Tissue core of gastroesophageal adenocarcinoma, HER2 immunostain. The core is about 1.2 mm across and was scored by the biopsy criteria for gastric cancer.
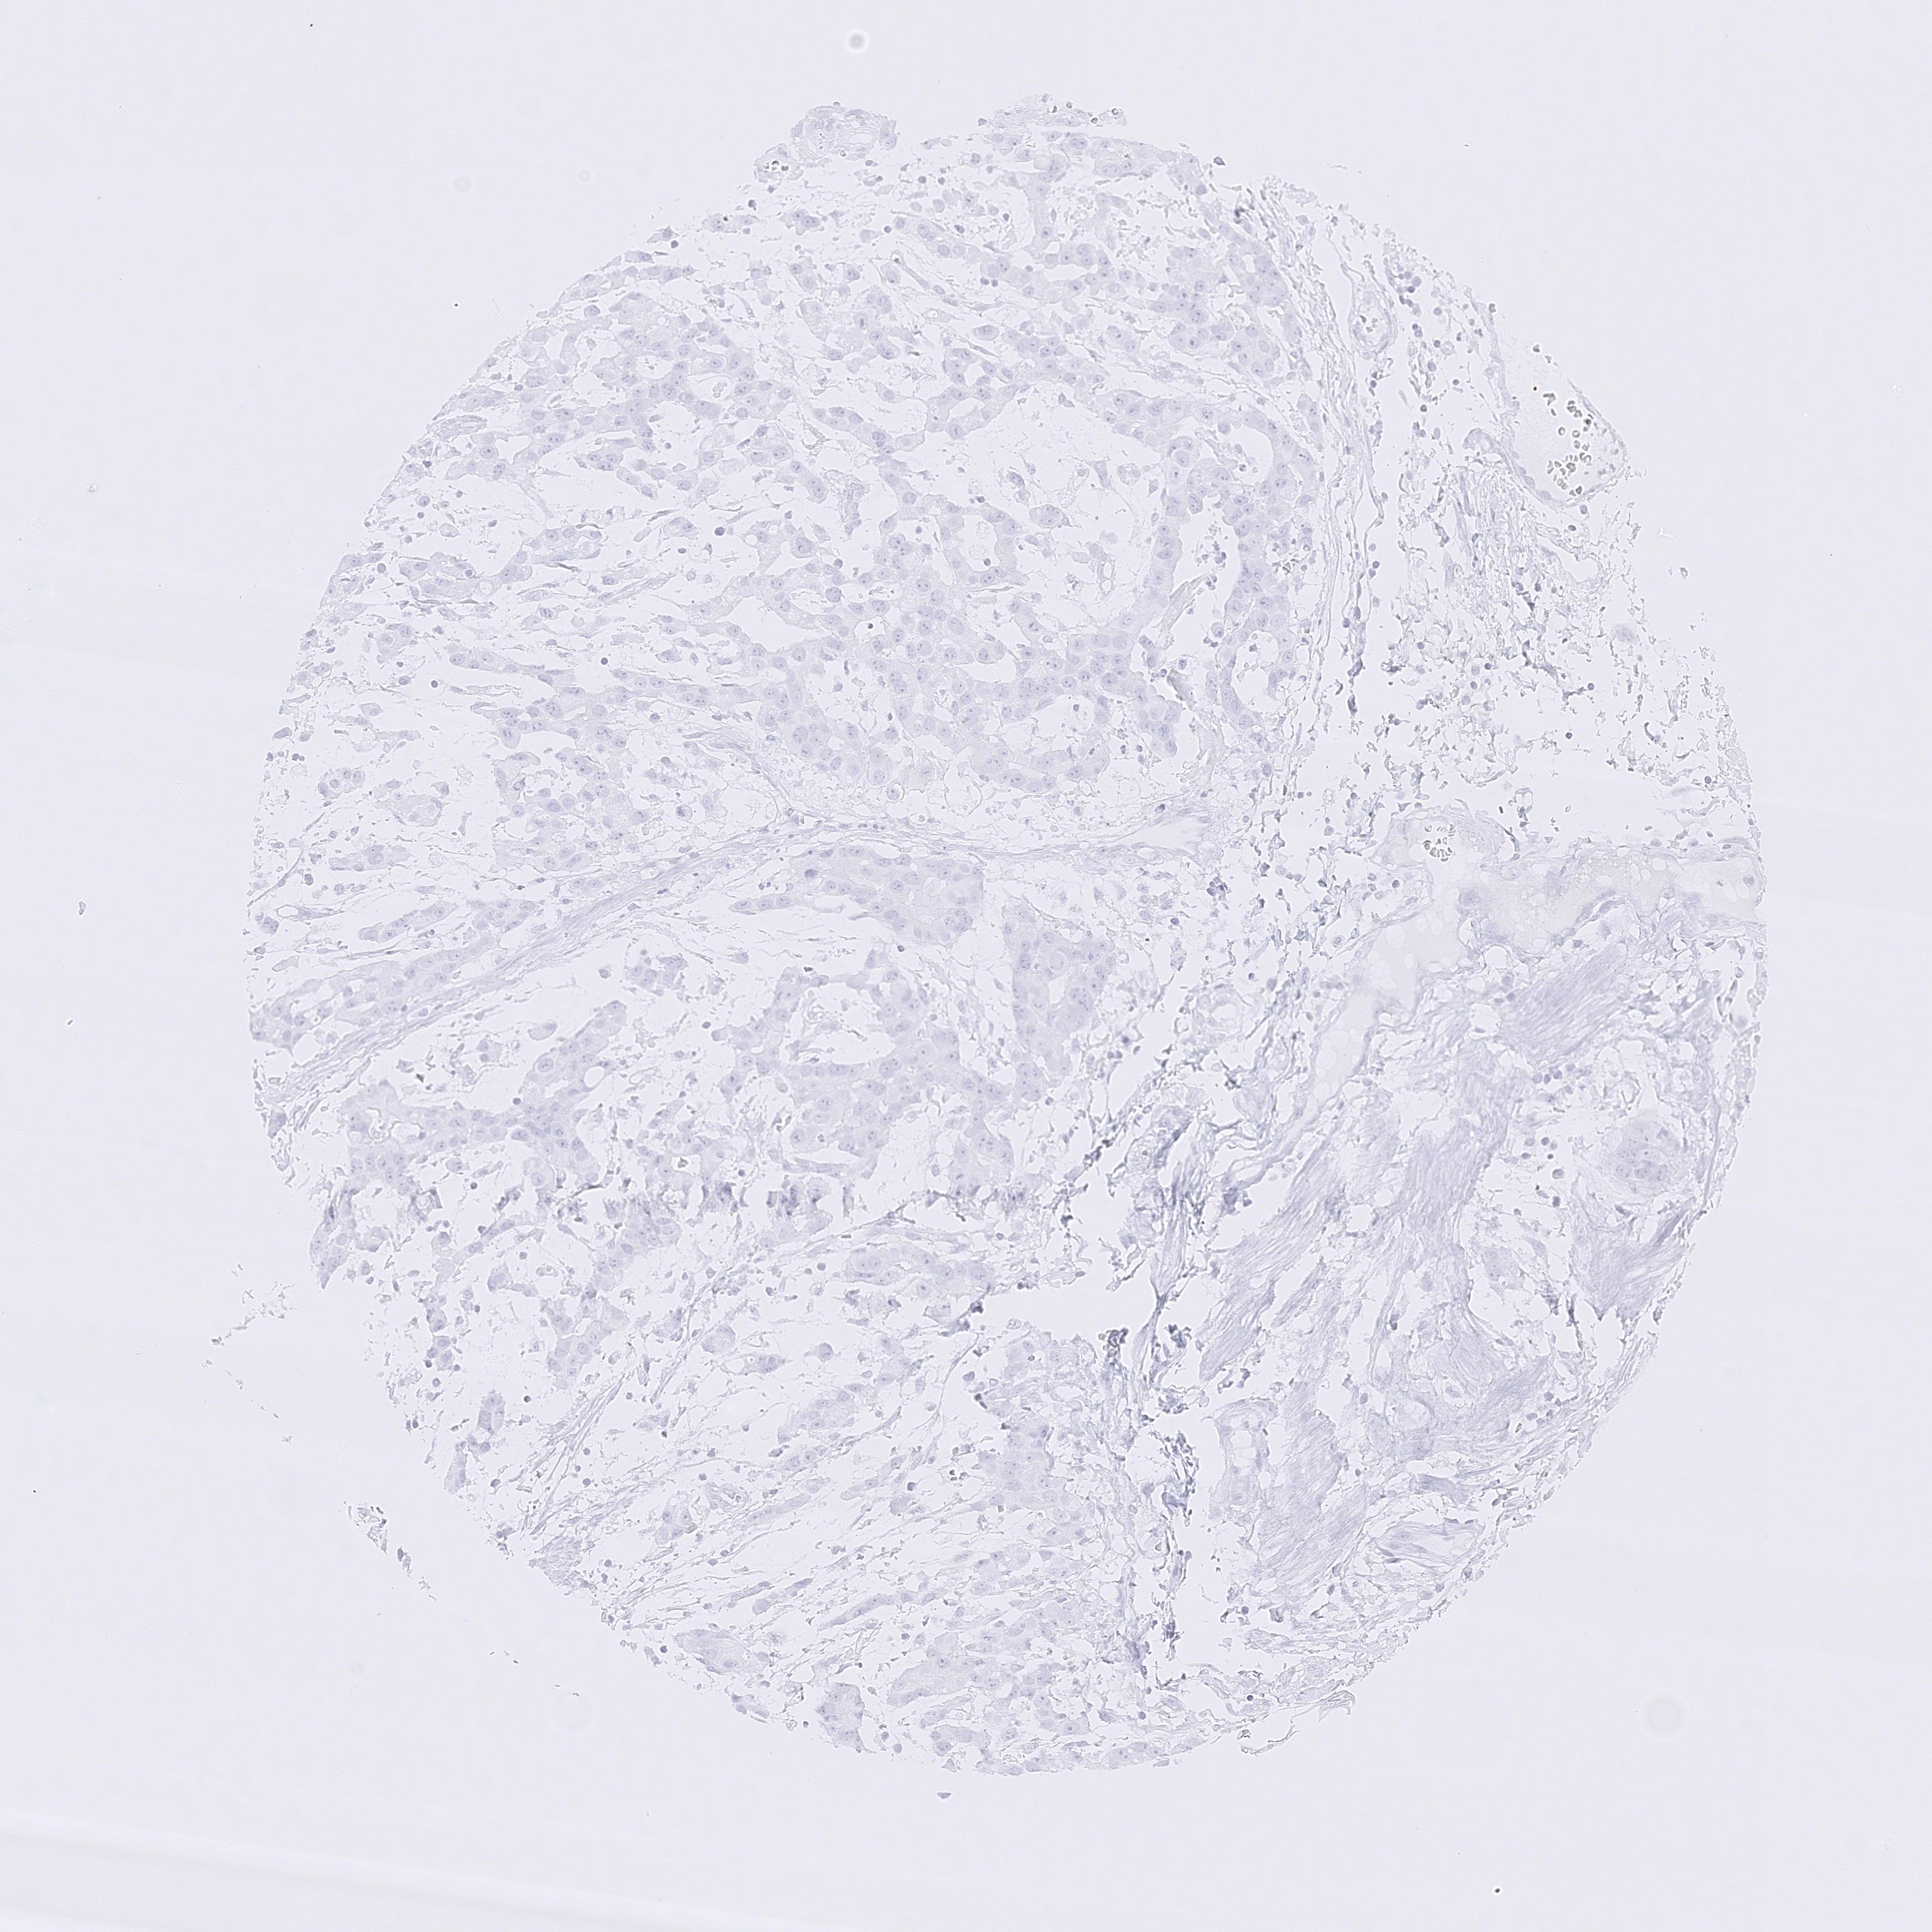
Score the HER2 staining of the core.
Negative for HER2 by immunohistochemistry (score 0).